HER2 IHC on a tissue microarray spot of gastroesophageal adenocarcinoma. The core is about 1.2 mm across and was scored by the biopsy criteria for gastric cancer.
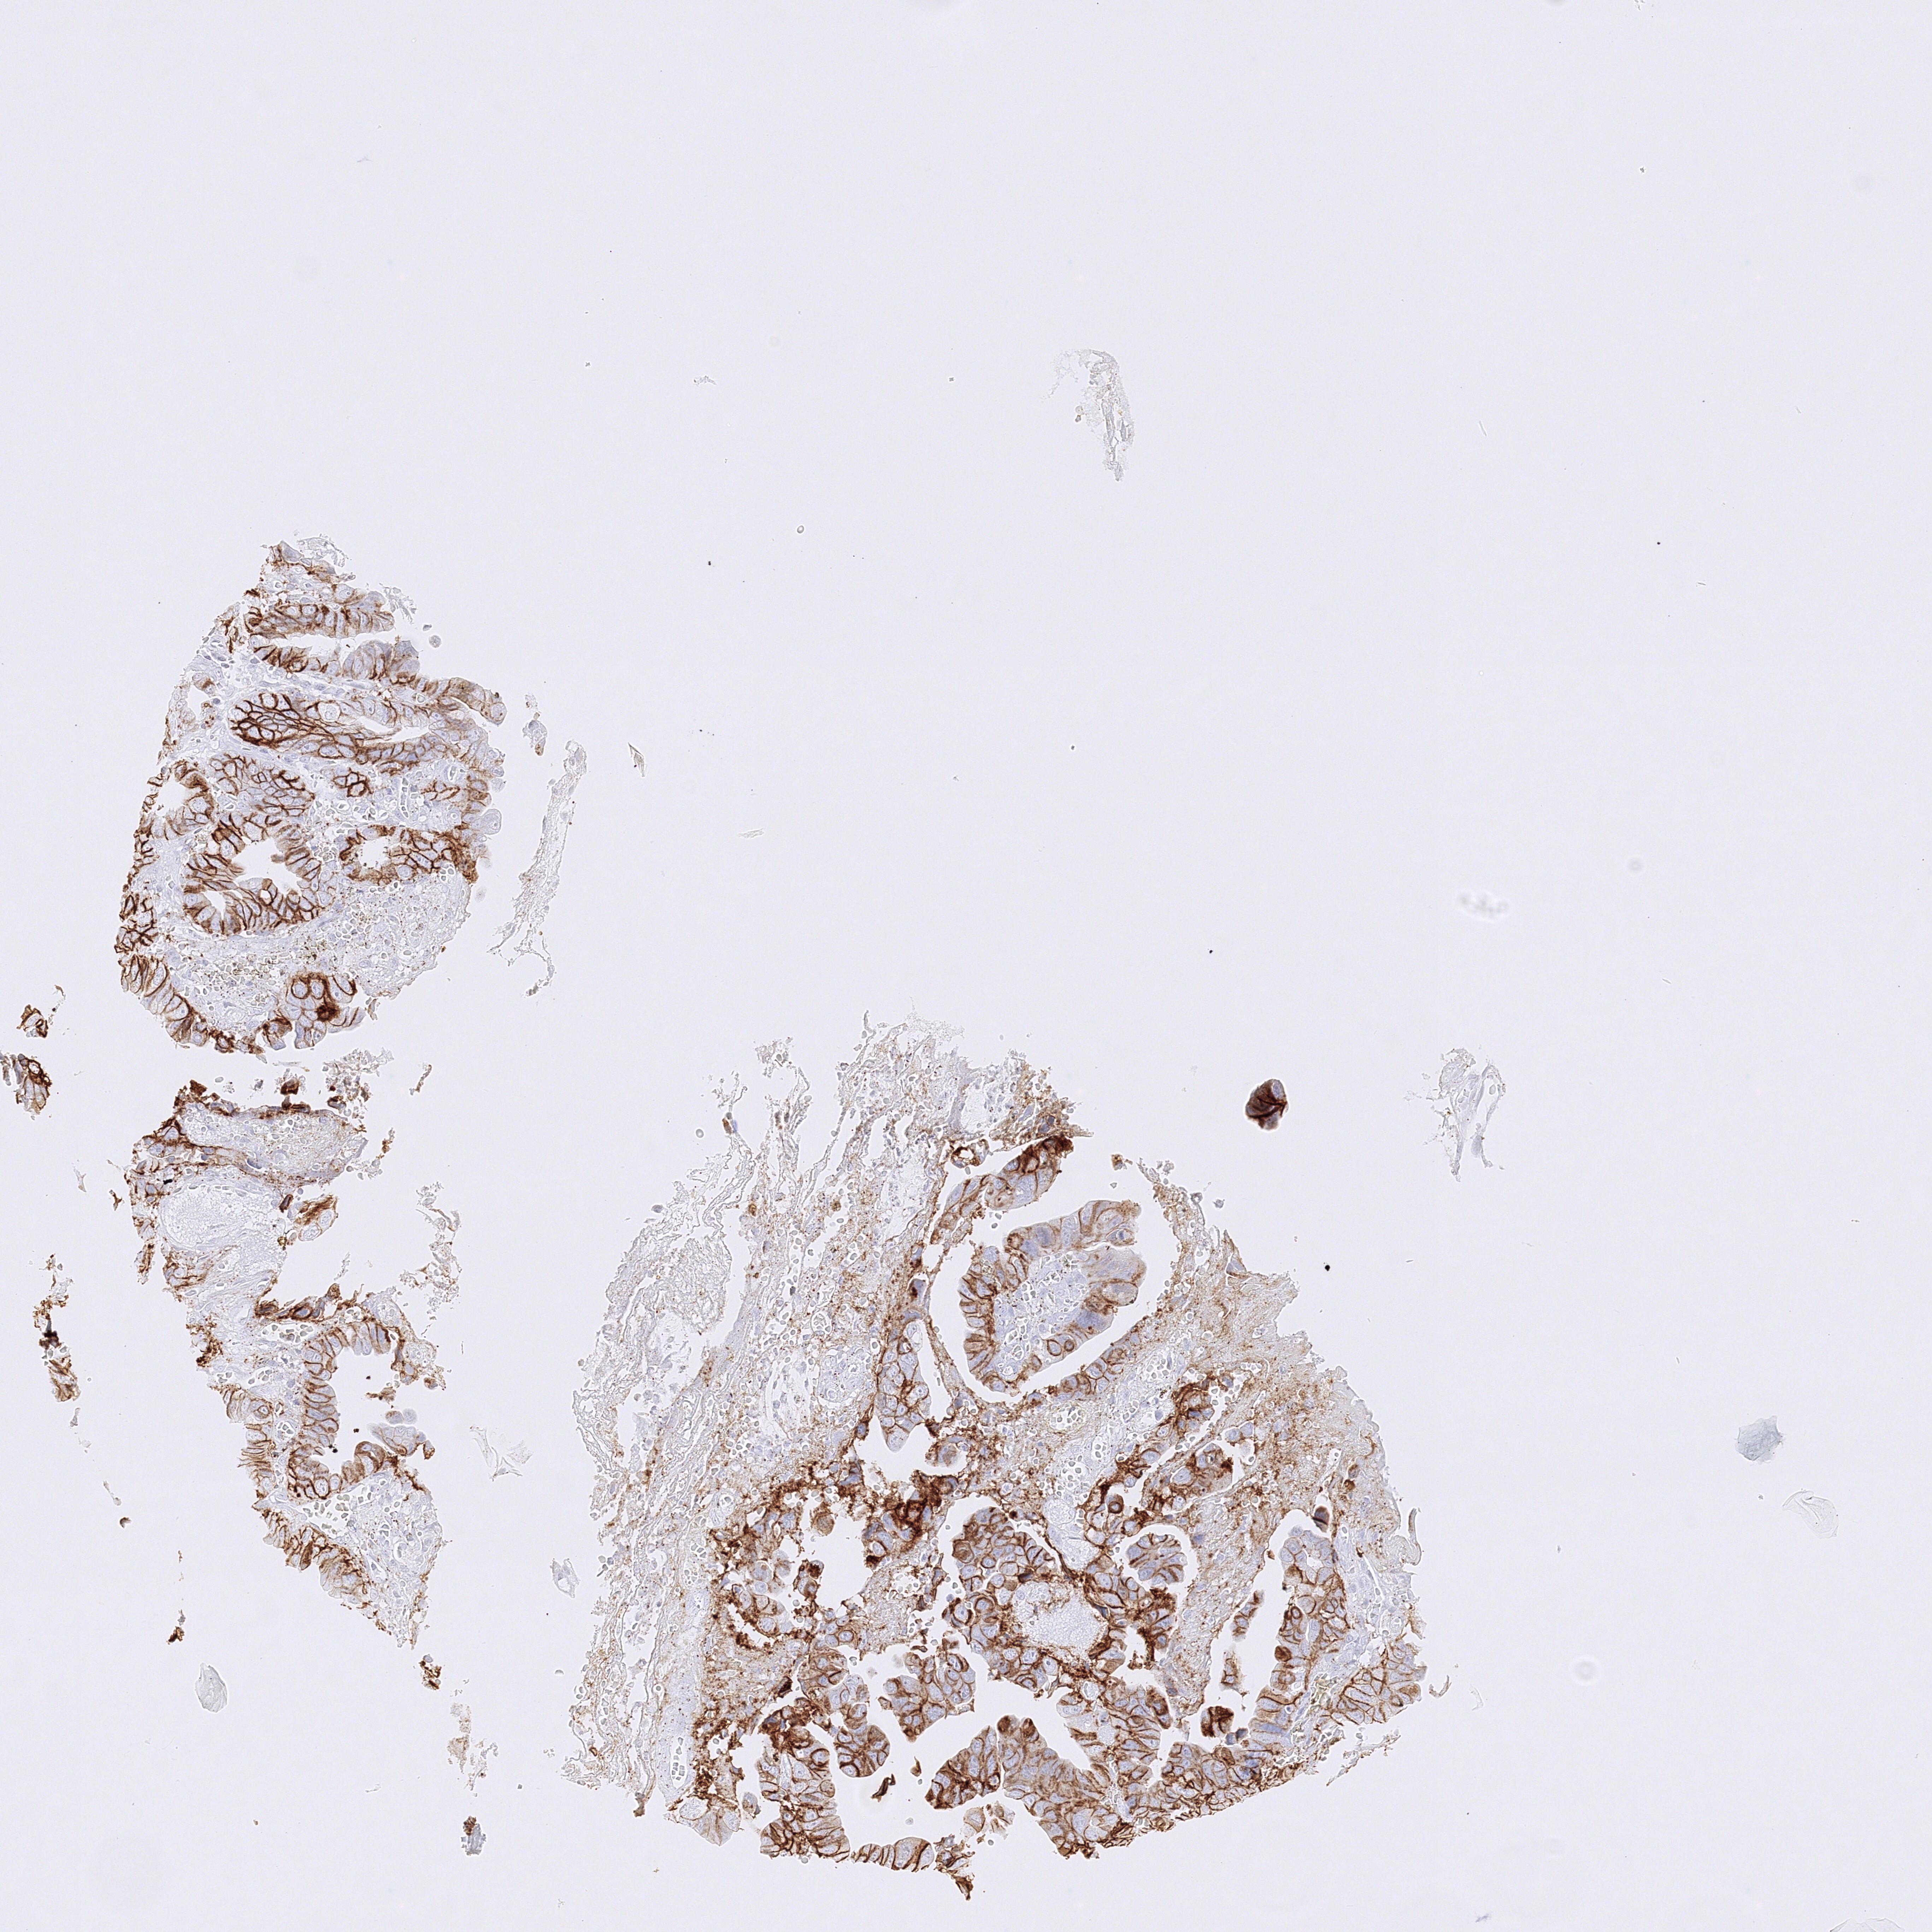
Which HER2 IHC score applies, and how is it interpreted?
HER2 score 3+, defined as strong complete, basolateral or lateral membrane staining in a group of at least 5 tumor cells. The result is positive.